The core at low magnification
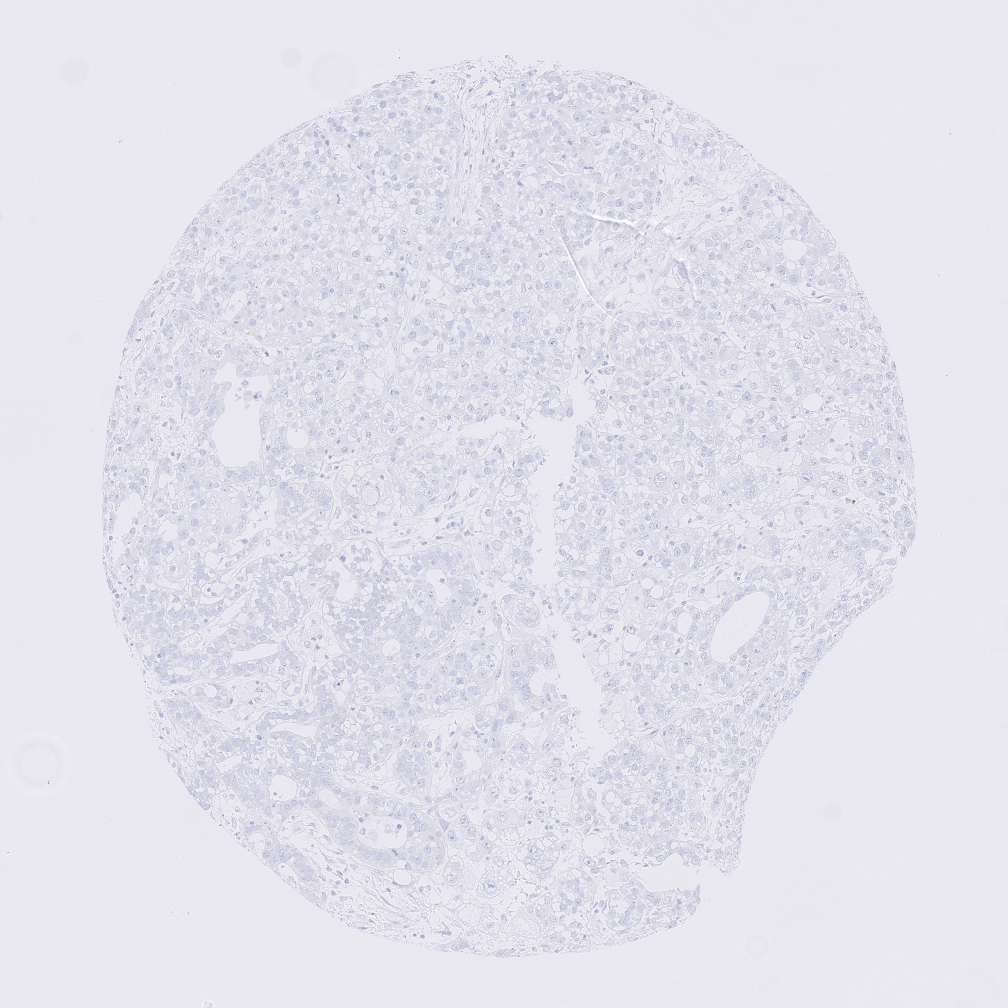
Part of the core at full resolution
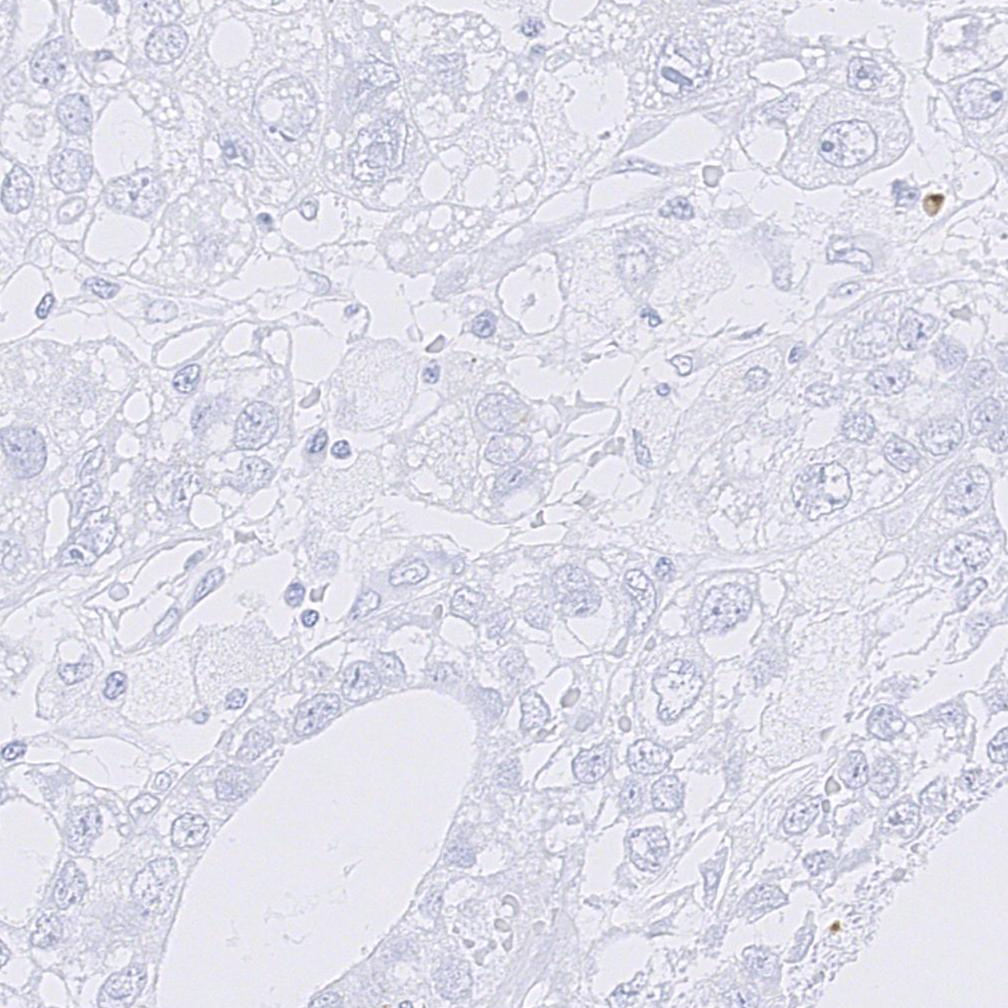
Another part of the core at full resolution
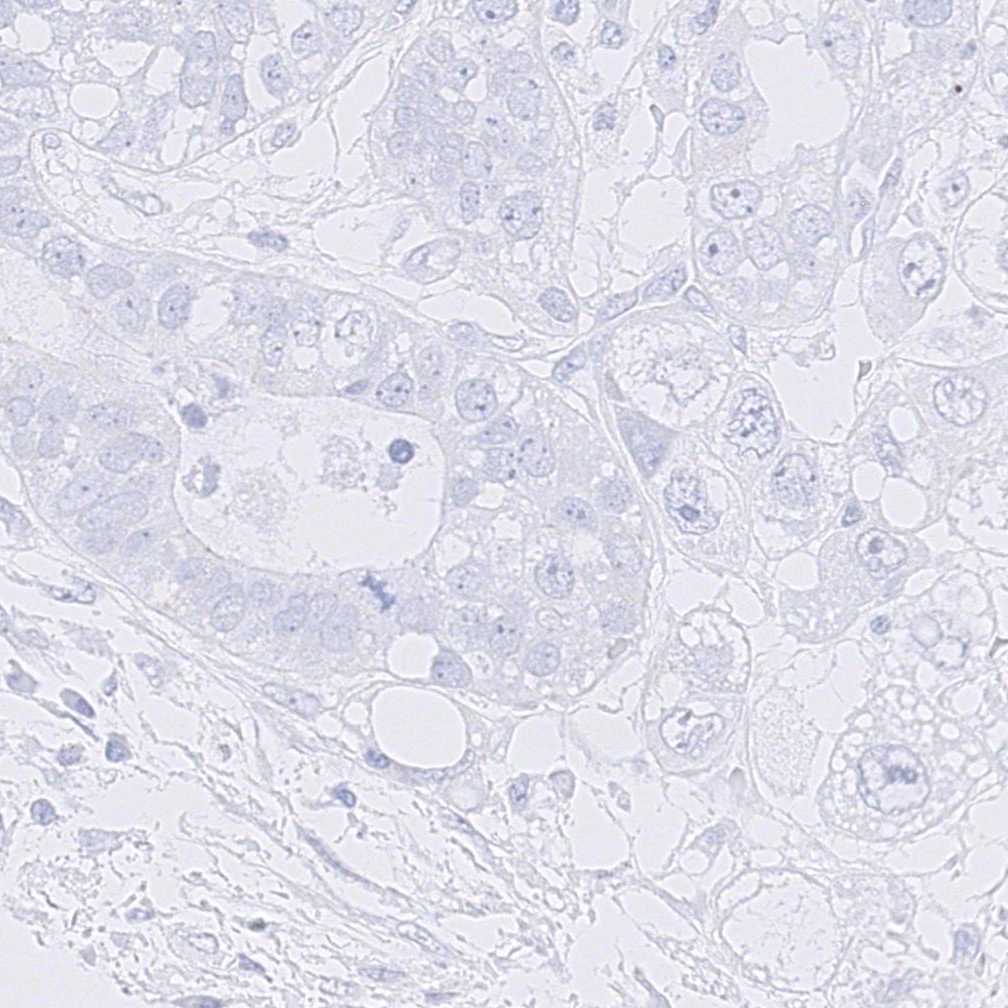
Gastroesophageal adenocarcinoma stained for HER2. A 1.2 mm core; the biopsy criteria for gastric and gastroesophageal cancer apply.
HER2 IHC score: 0 (negative).